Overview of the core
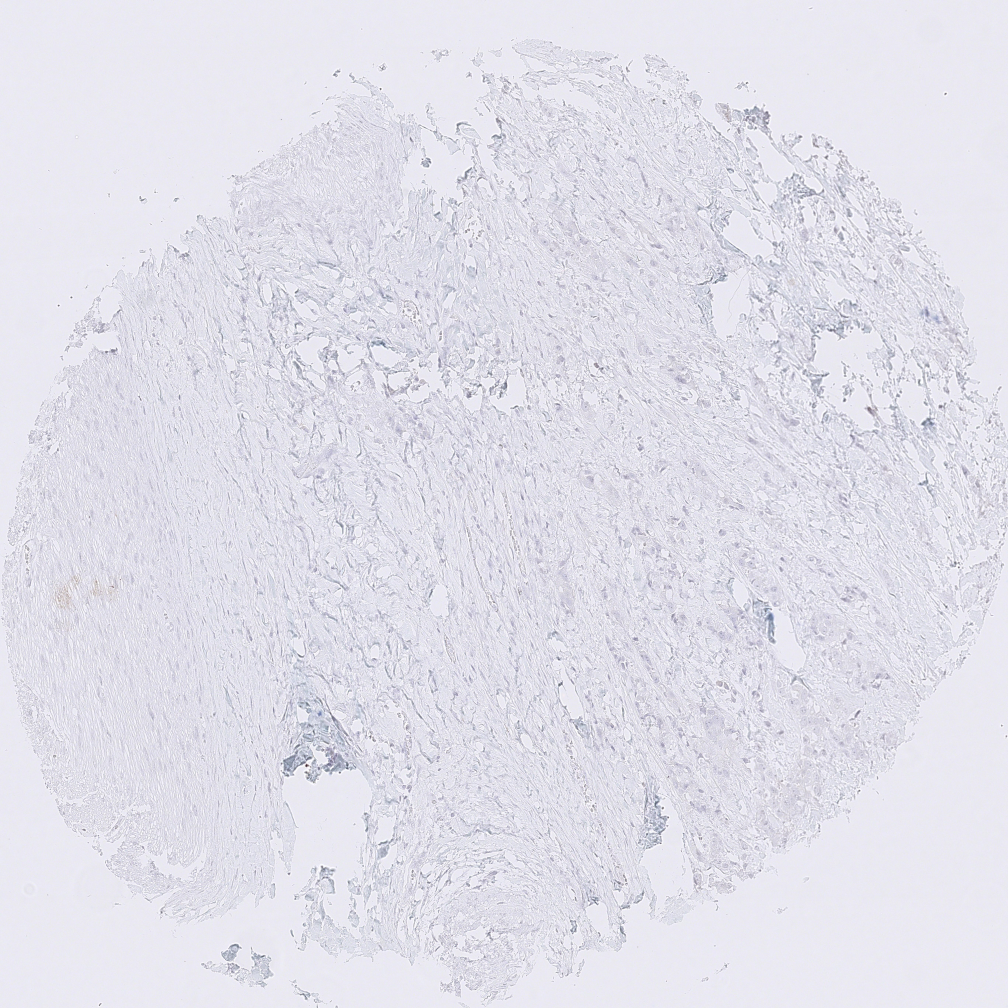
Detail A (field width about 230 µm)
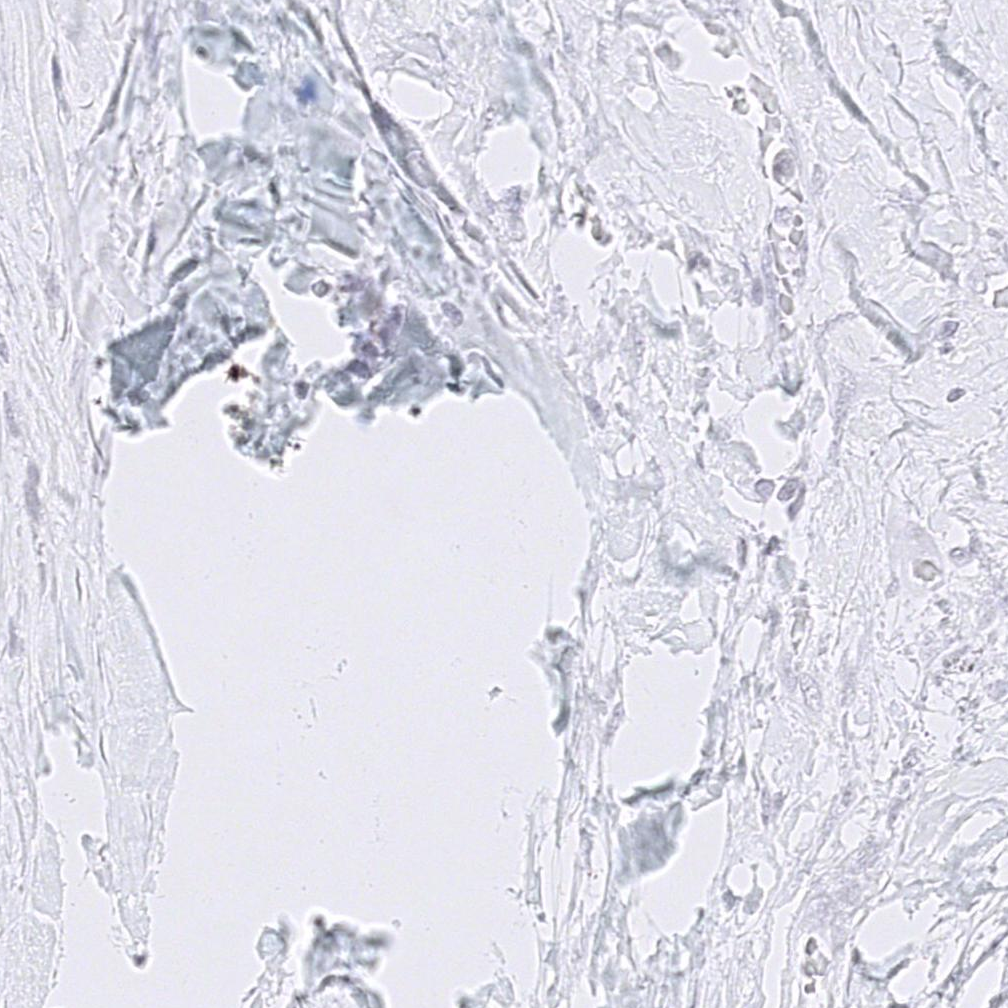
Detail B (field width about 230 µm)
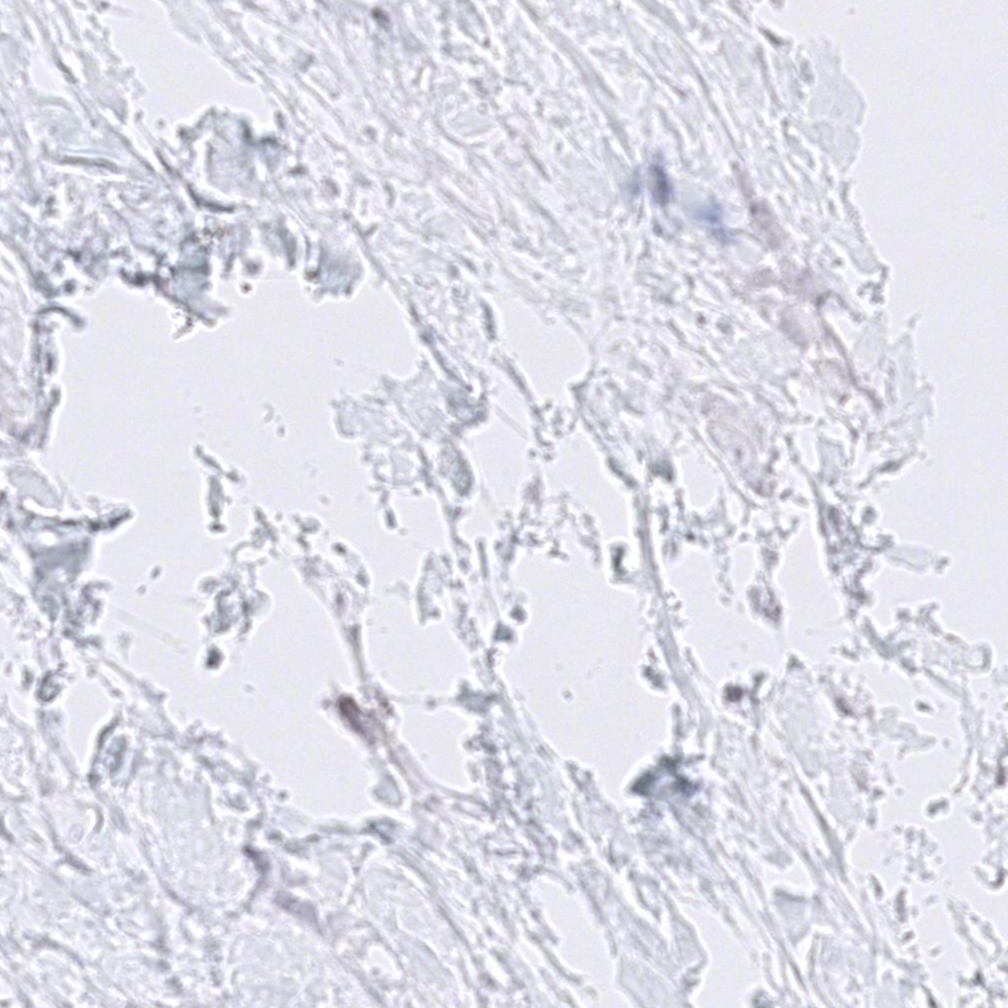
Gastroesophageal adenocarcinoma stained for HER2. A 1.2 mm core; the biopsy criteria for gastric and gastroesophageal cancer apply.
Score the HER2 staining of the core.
Score 0, which is negative.